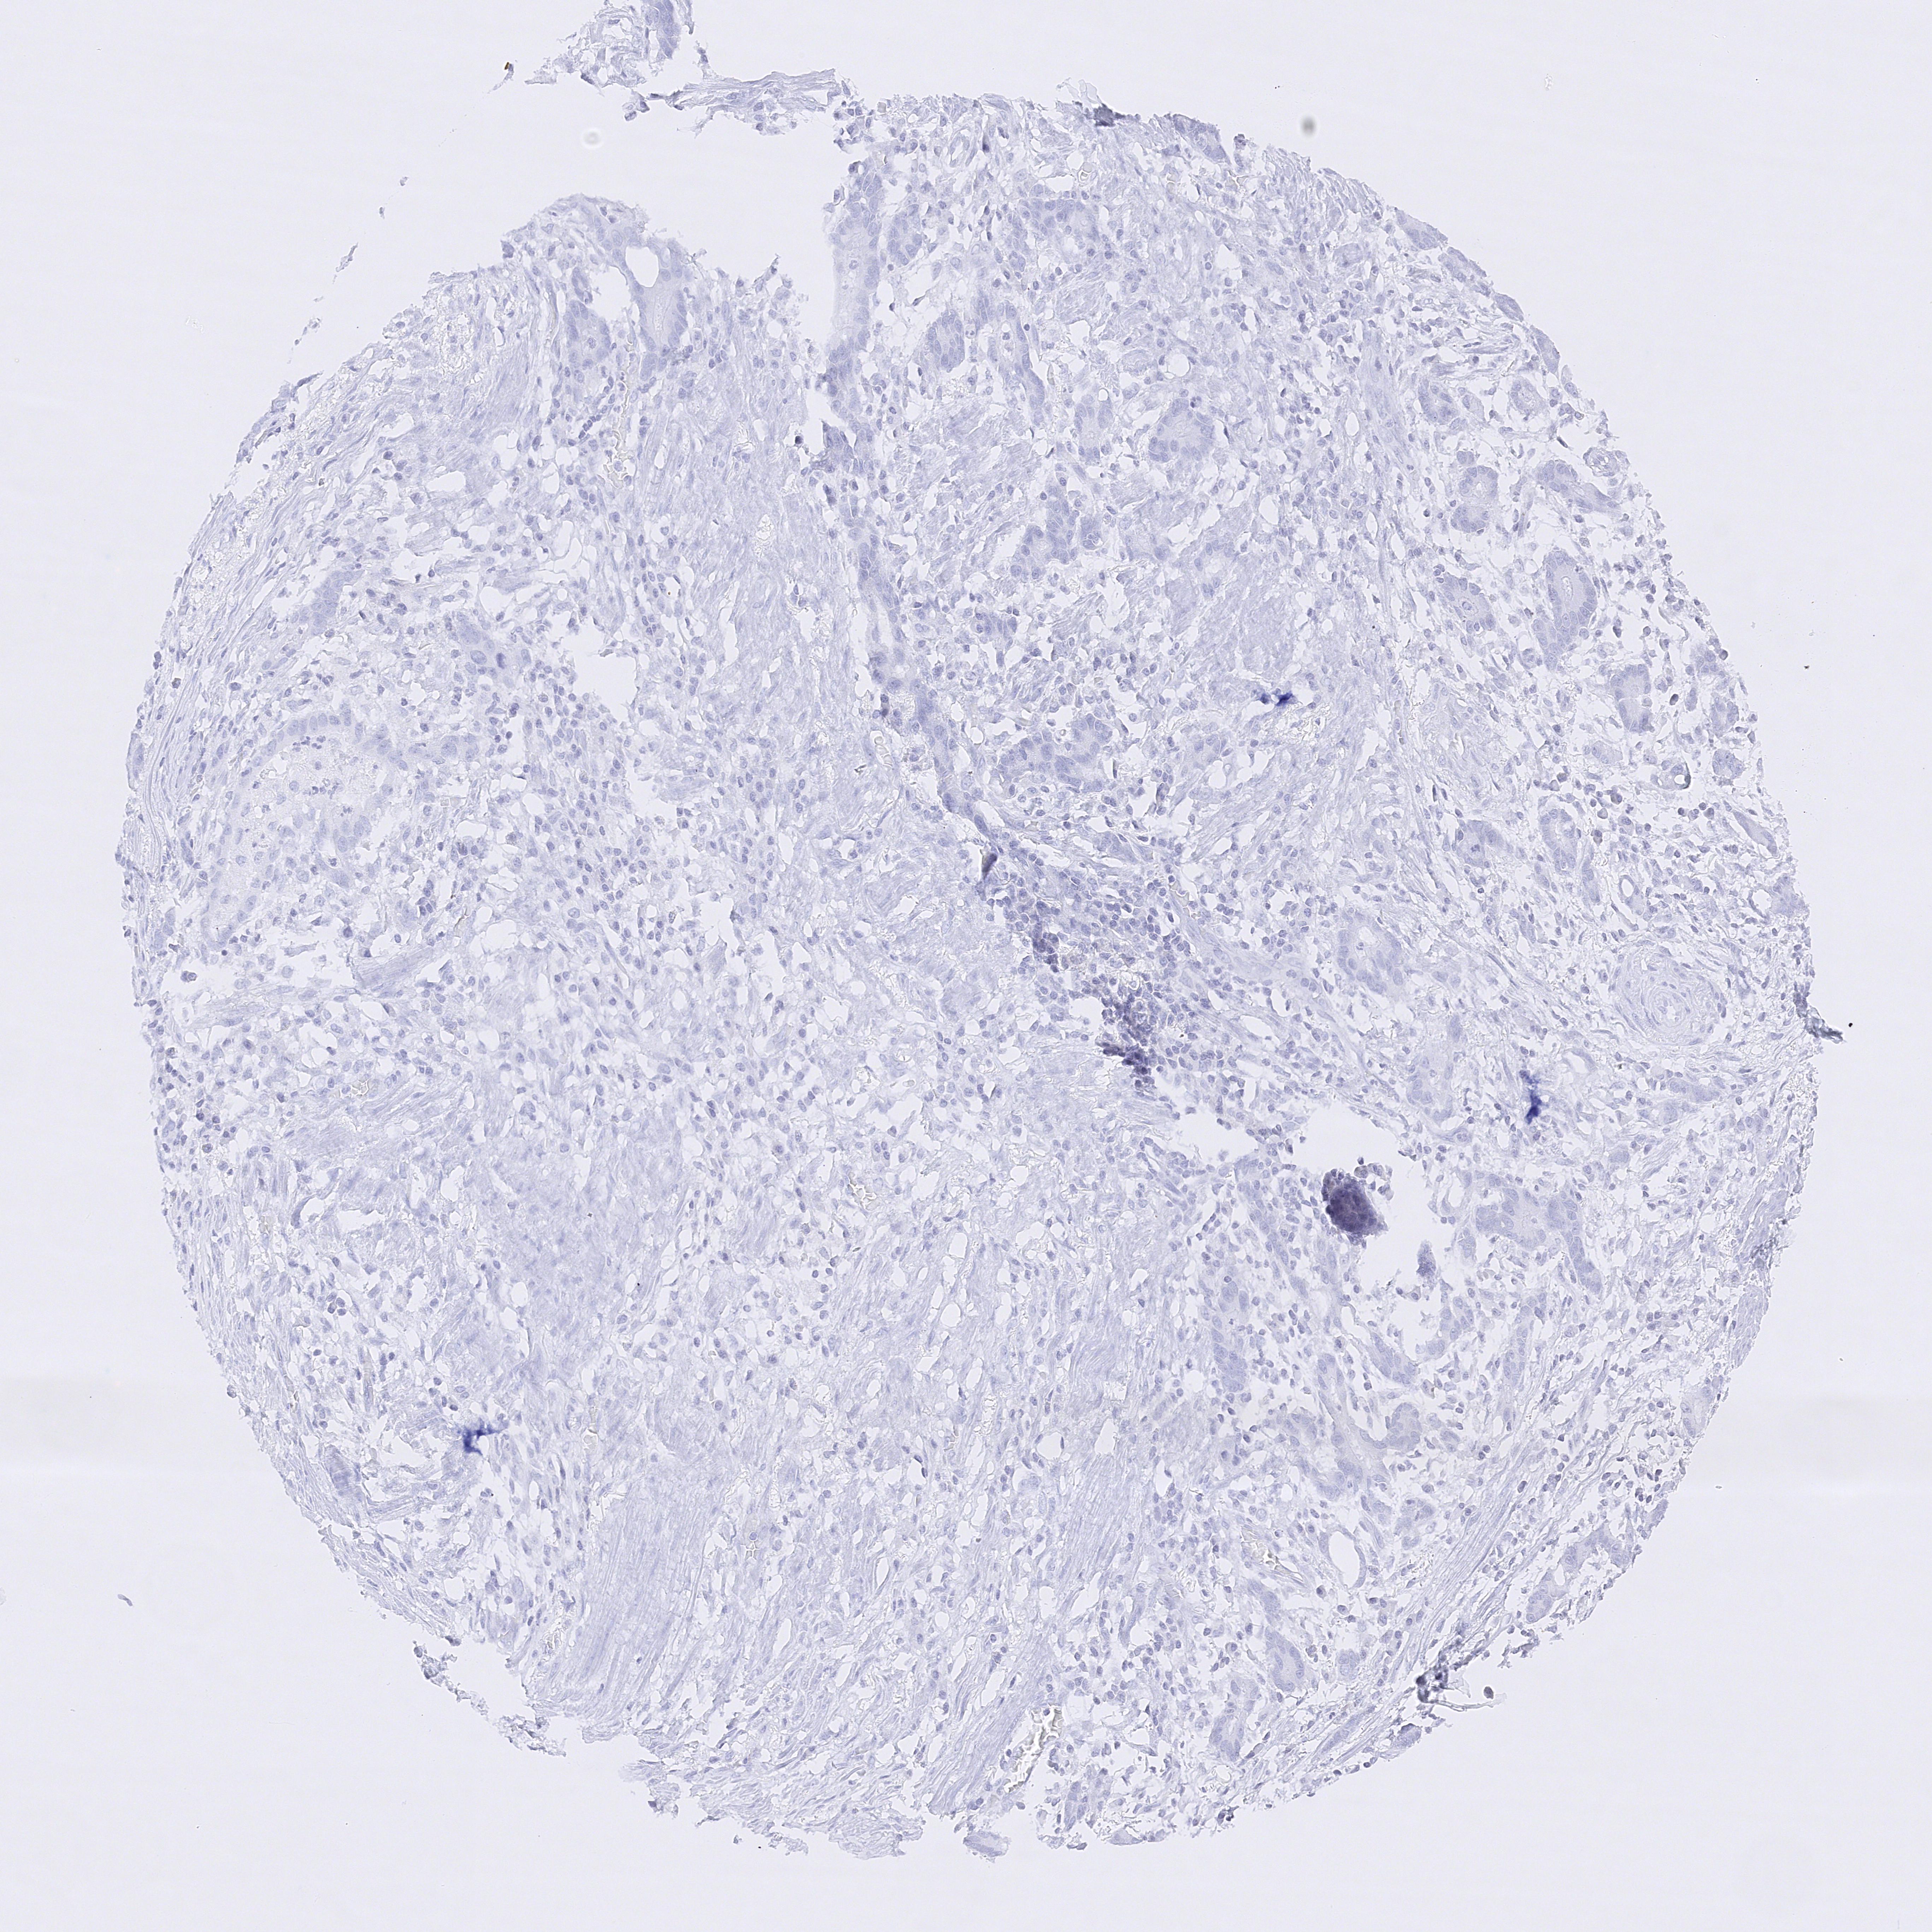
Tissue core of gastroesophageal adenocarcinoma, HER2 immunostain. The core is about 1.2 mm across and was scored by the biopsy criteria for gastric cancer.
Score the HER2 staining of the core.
HER2 IHC score 0, defined as no group of 5 or more tumor cells with membrane staining. The result is negative.